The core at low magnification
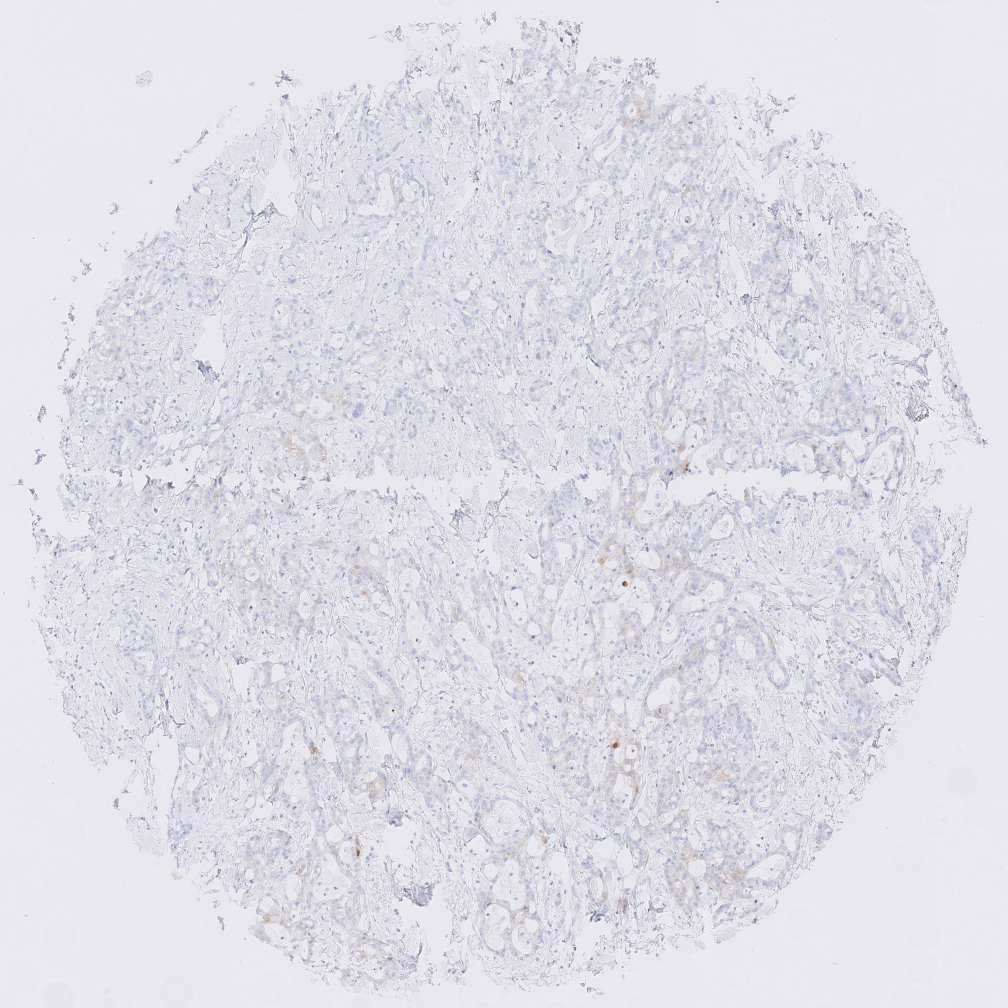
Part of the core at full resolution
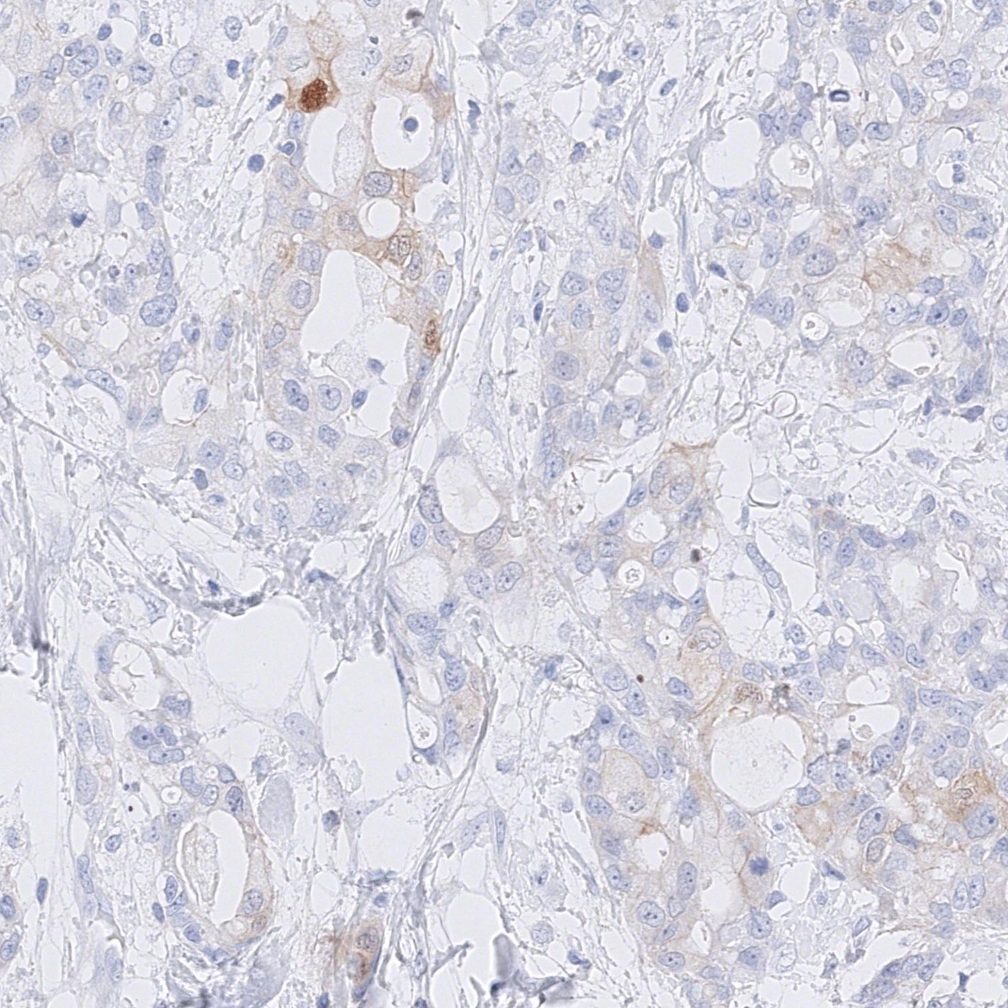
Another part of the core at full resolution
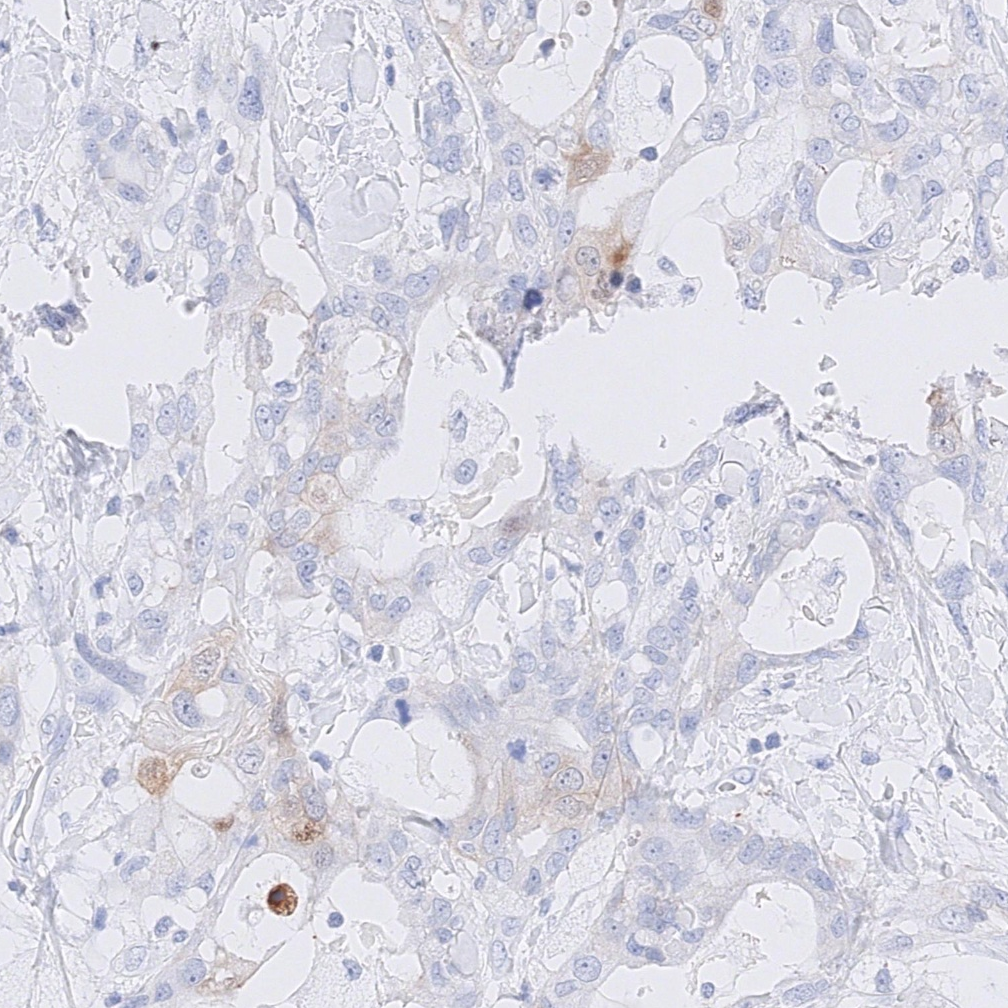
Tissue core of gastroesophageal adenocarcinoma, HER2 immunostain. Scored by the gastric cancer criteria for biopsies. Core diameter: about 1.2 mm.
HER2 status: negative